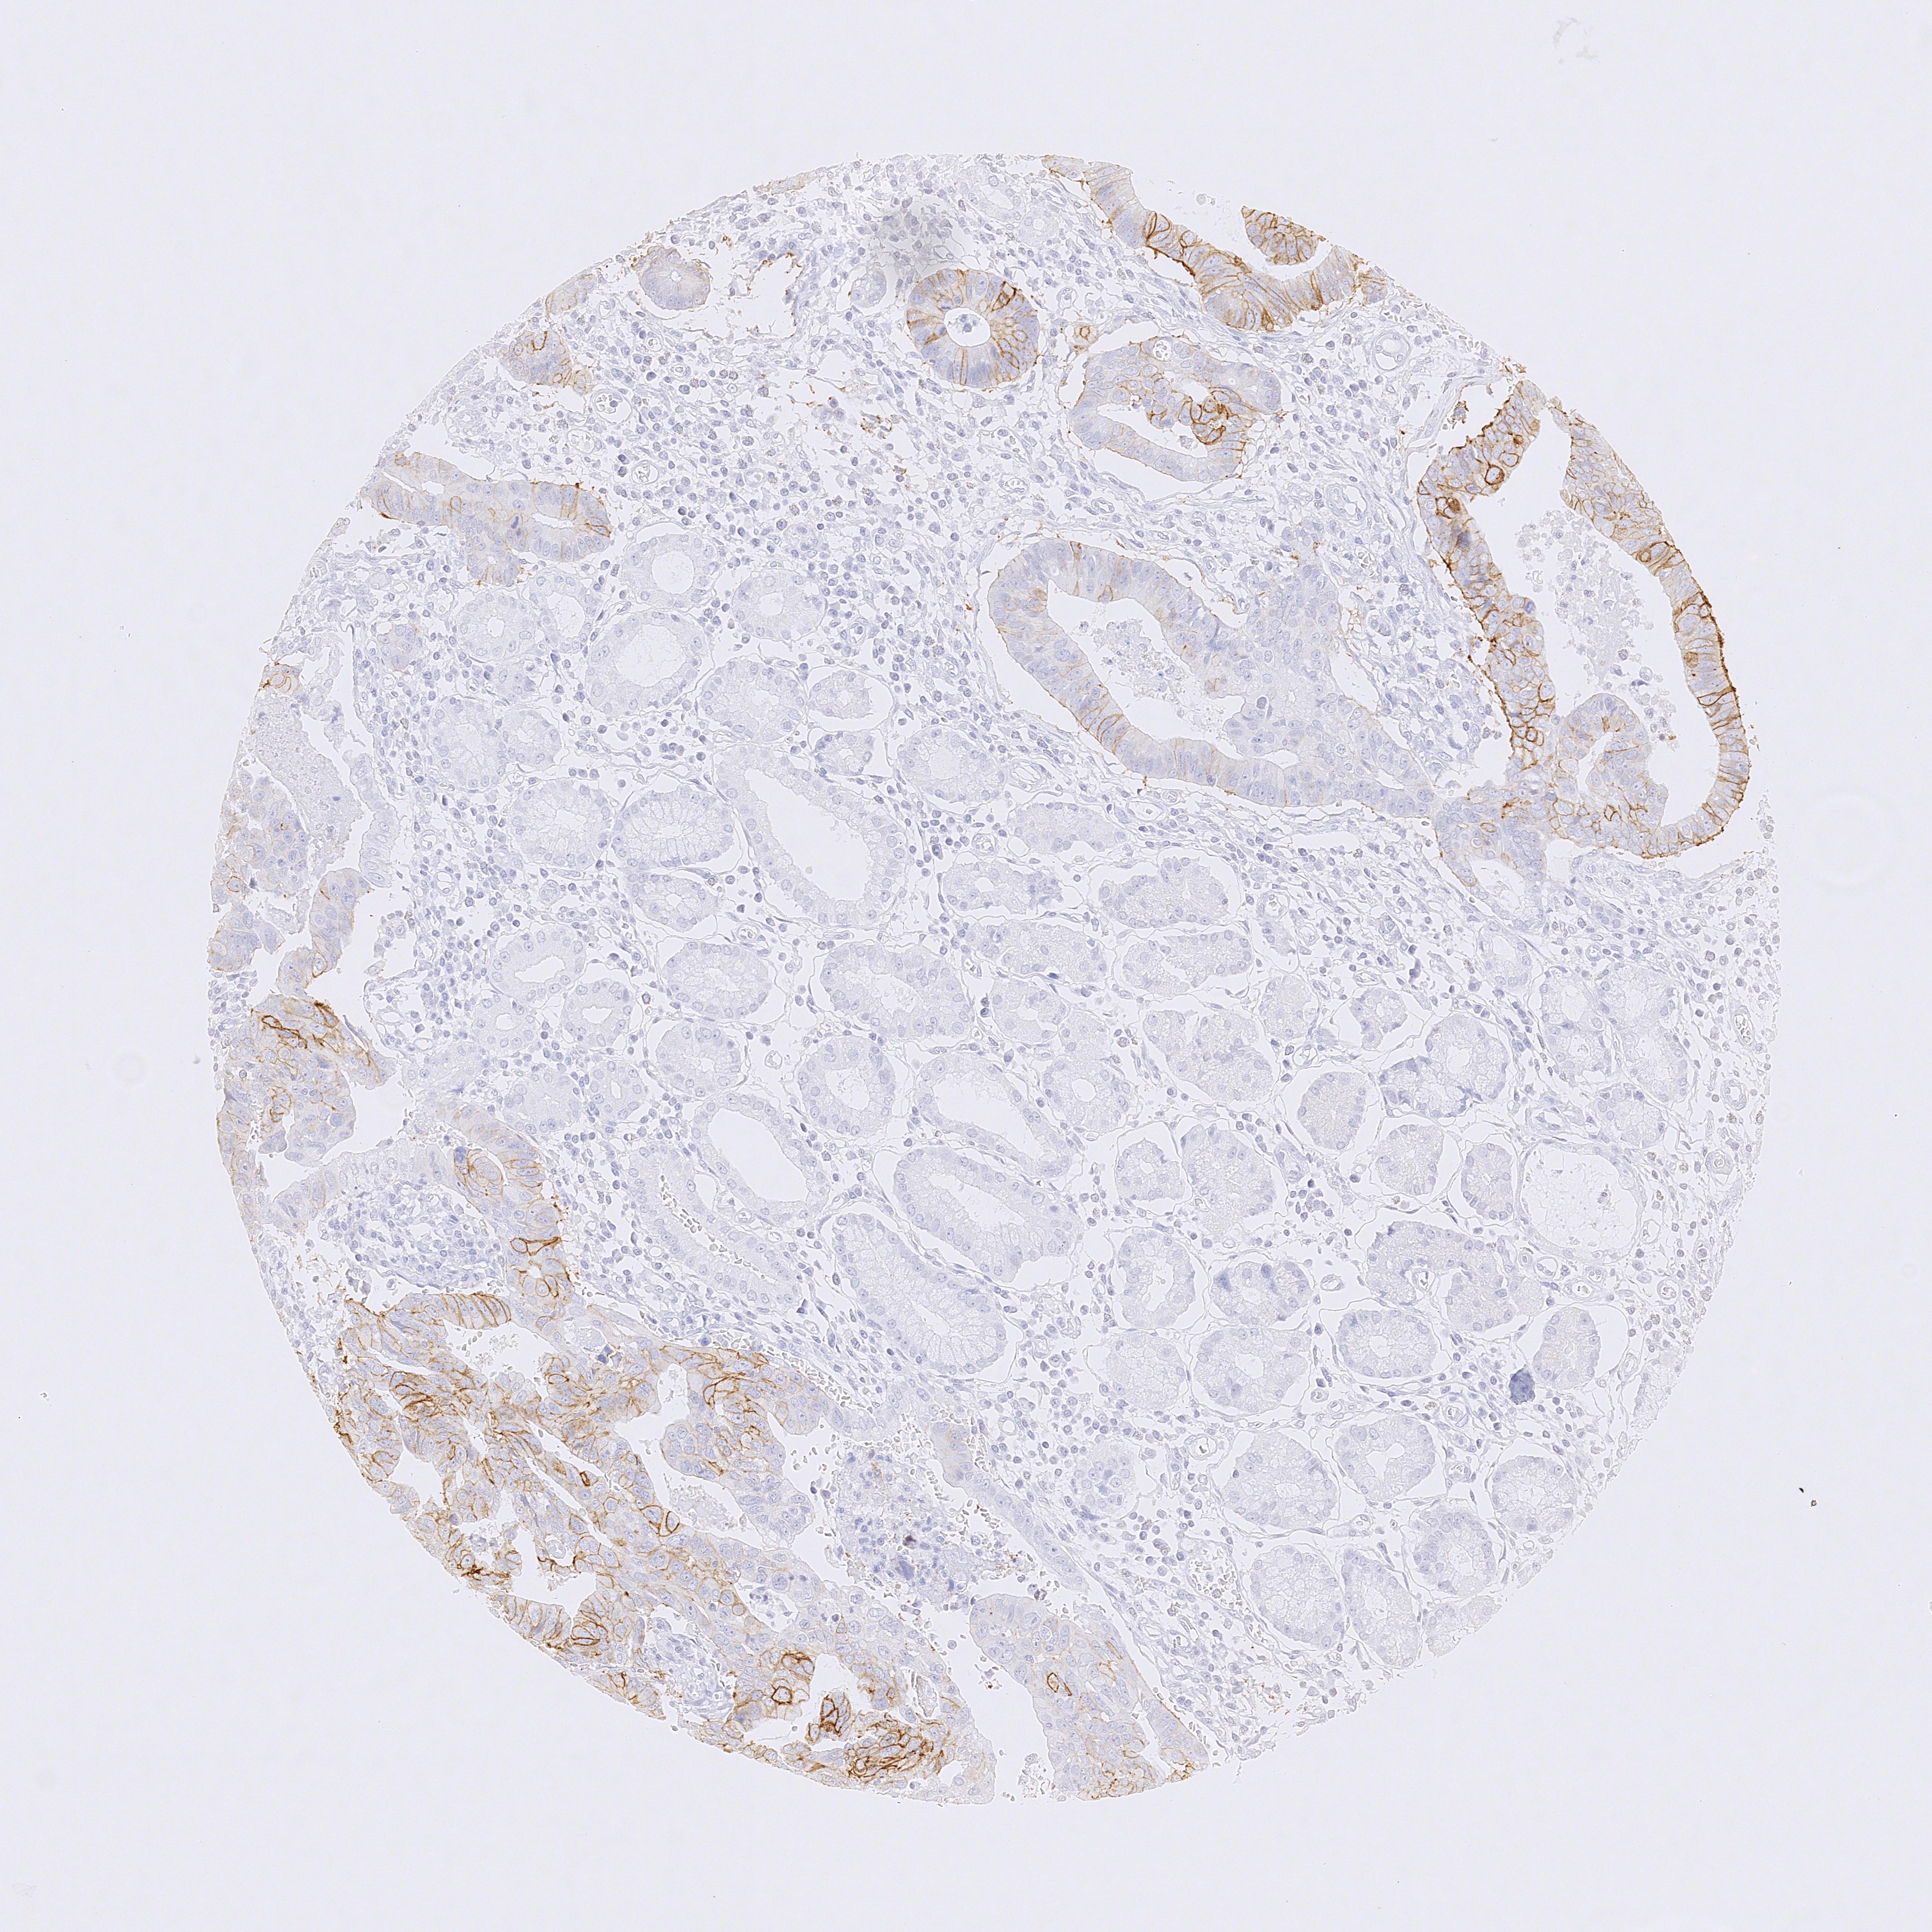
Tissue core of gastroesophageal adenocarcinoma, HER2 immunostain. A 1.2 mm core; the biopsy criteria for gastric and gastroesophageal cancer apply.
Equivocal for HER2 by immunohistochemistry (score 2+).
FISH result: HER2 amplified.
The final HER2 status is positive.